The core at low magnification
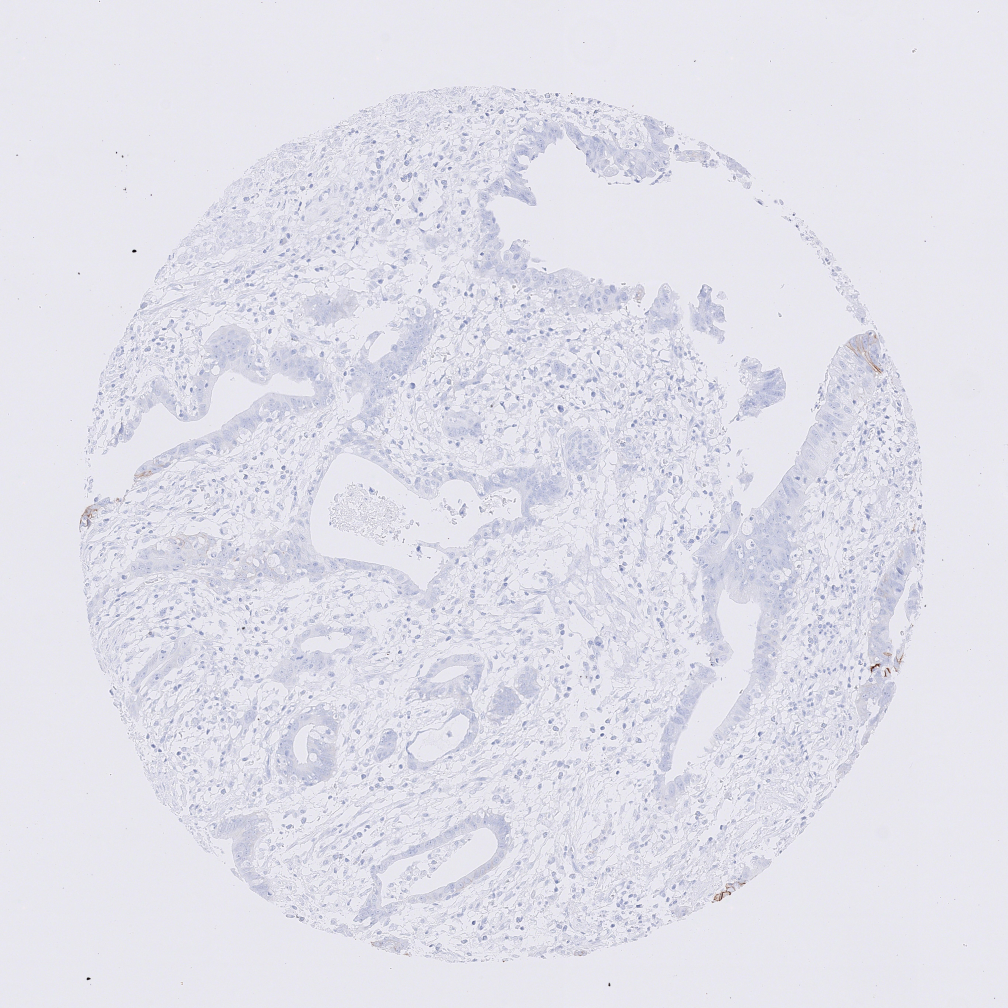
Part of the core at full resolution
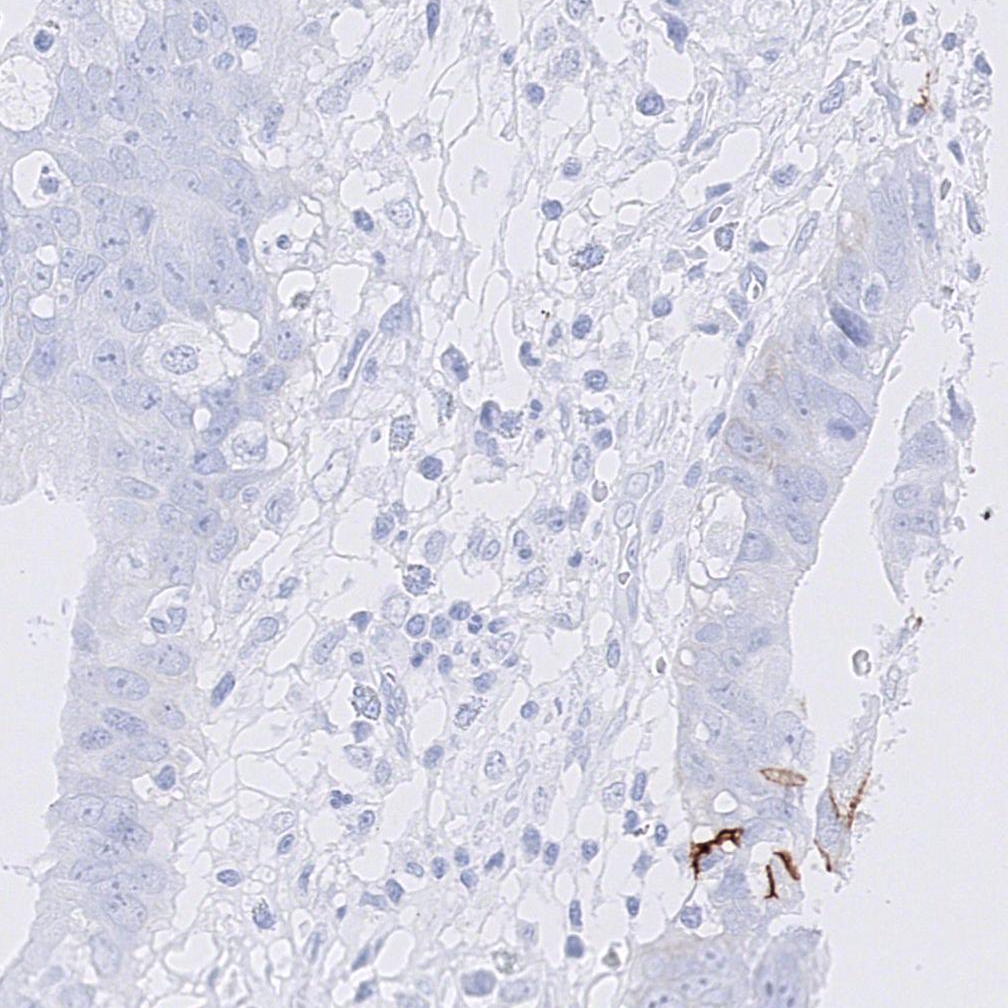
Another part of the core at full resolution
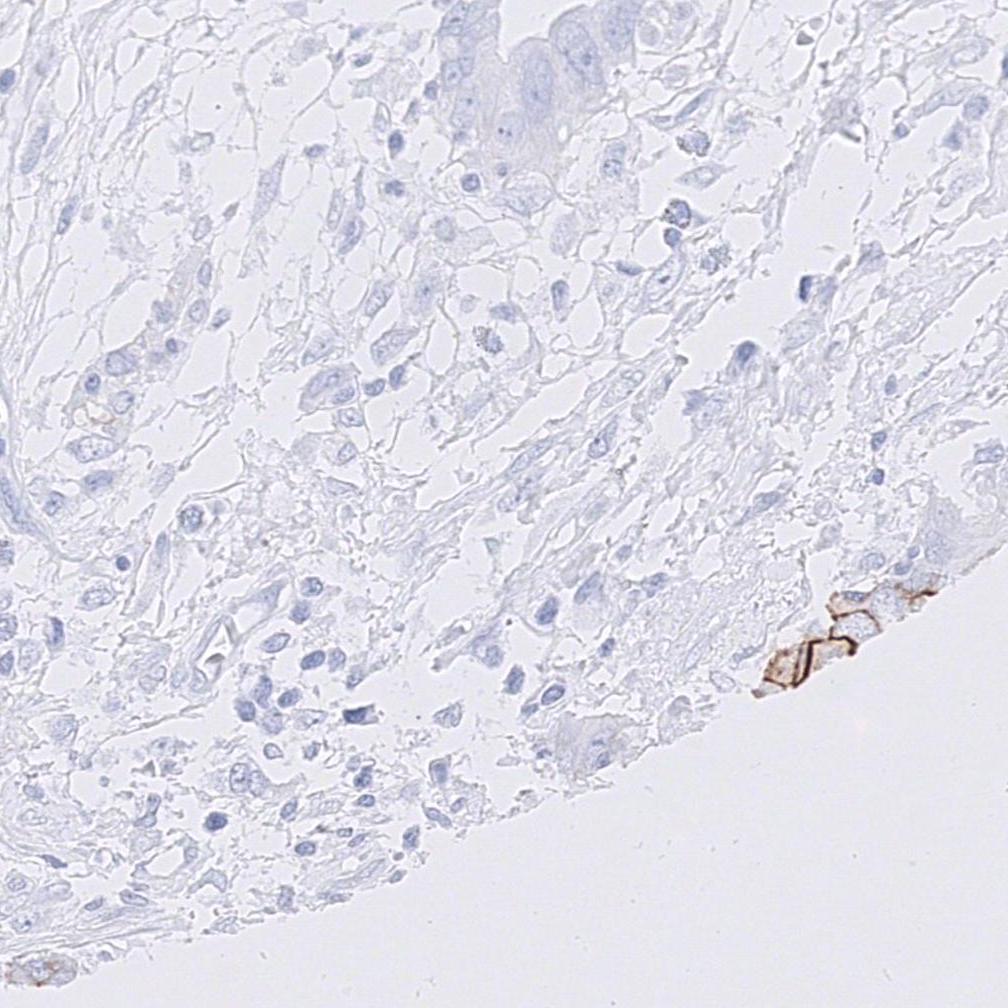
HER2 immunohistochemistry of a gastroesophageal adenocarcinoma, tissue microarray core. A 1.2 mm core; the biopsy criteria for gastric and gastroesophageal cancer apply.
HER2 IHC score 1+, negative.